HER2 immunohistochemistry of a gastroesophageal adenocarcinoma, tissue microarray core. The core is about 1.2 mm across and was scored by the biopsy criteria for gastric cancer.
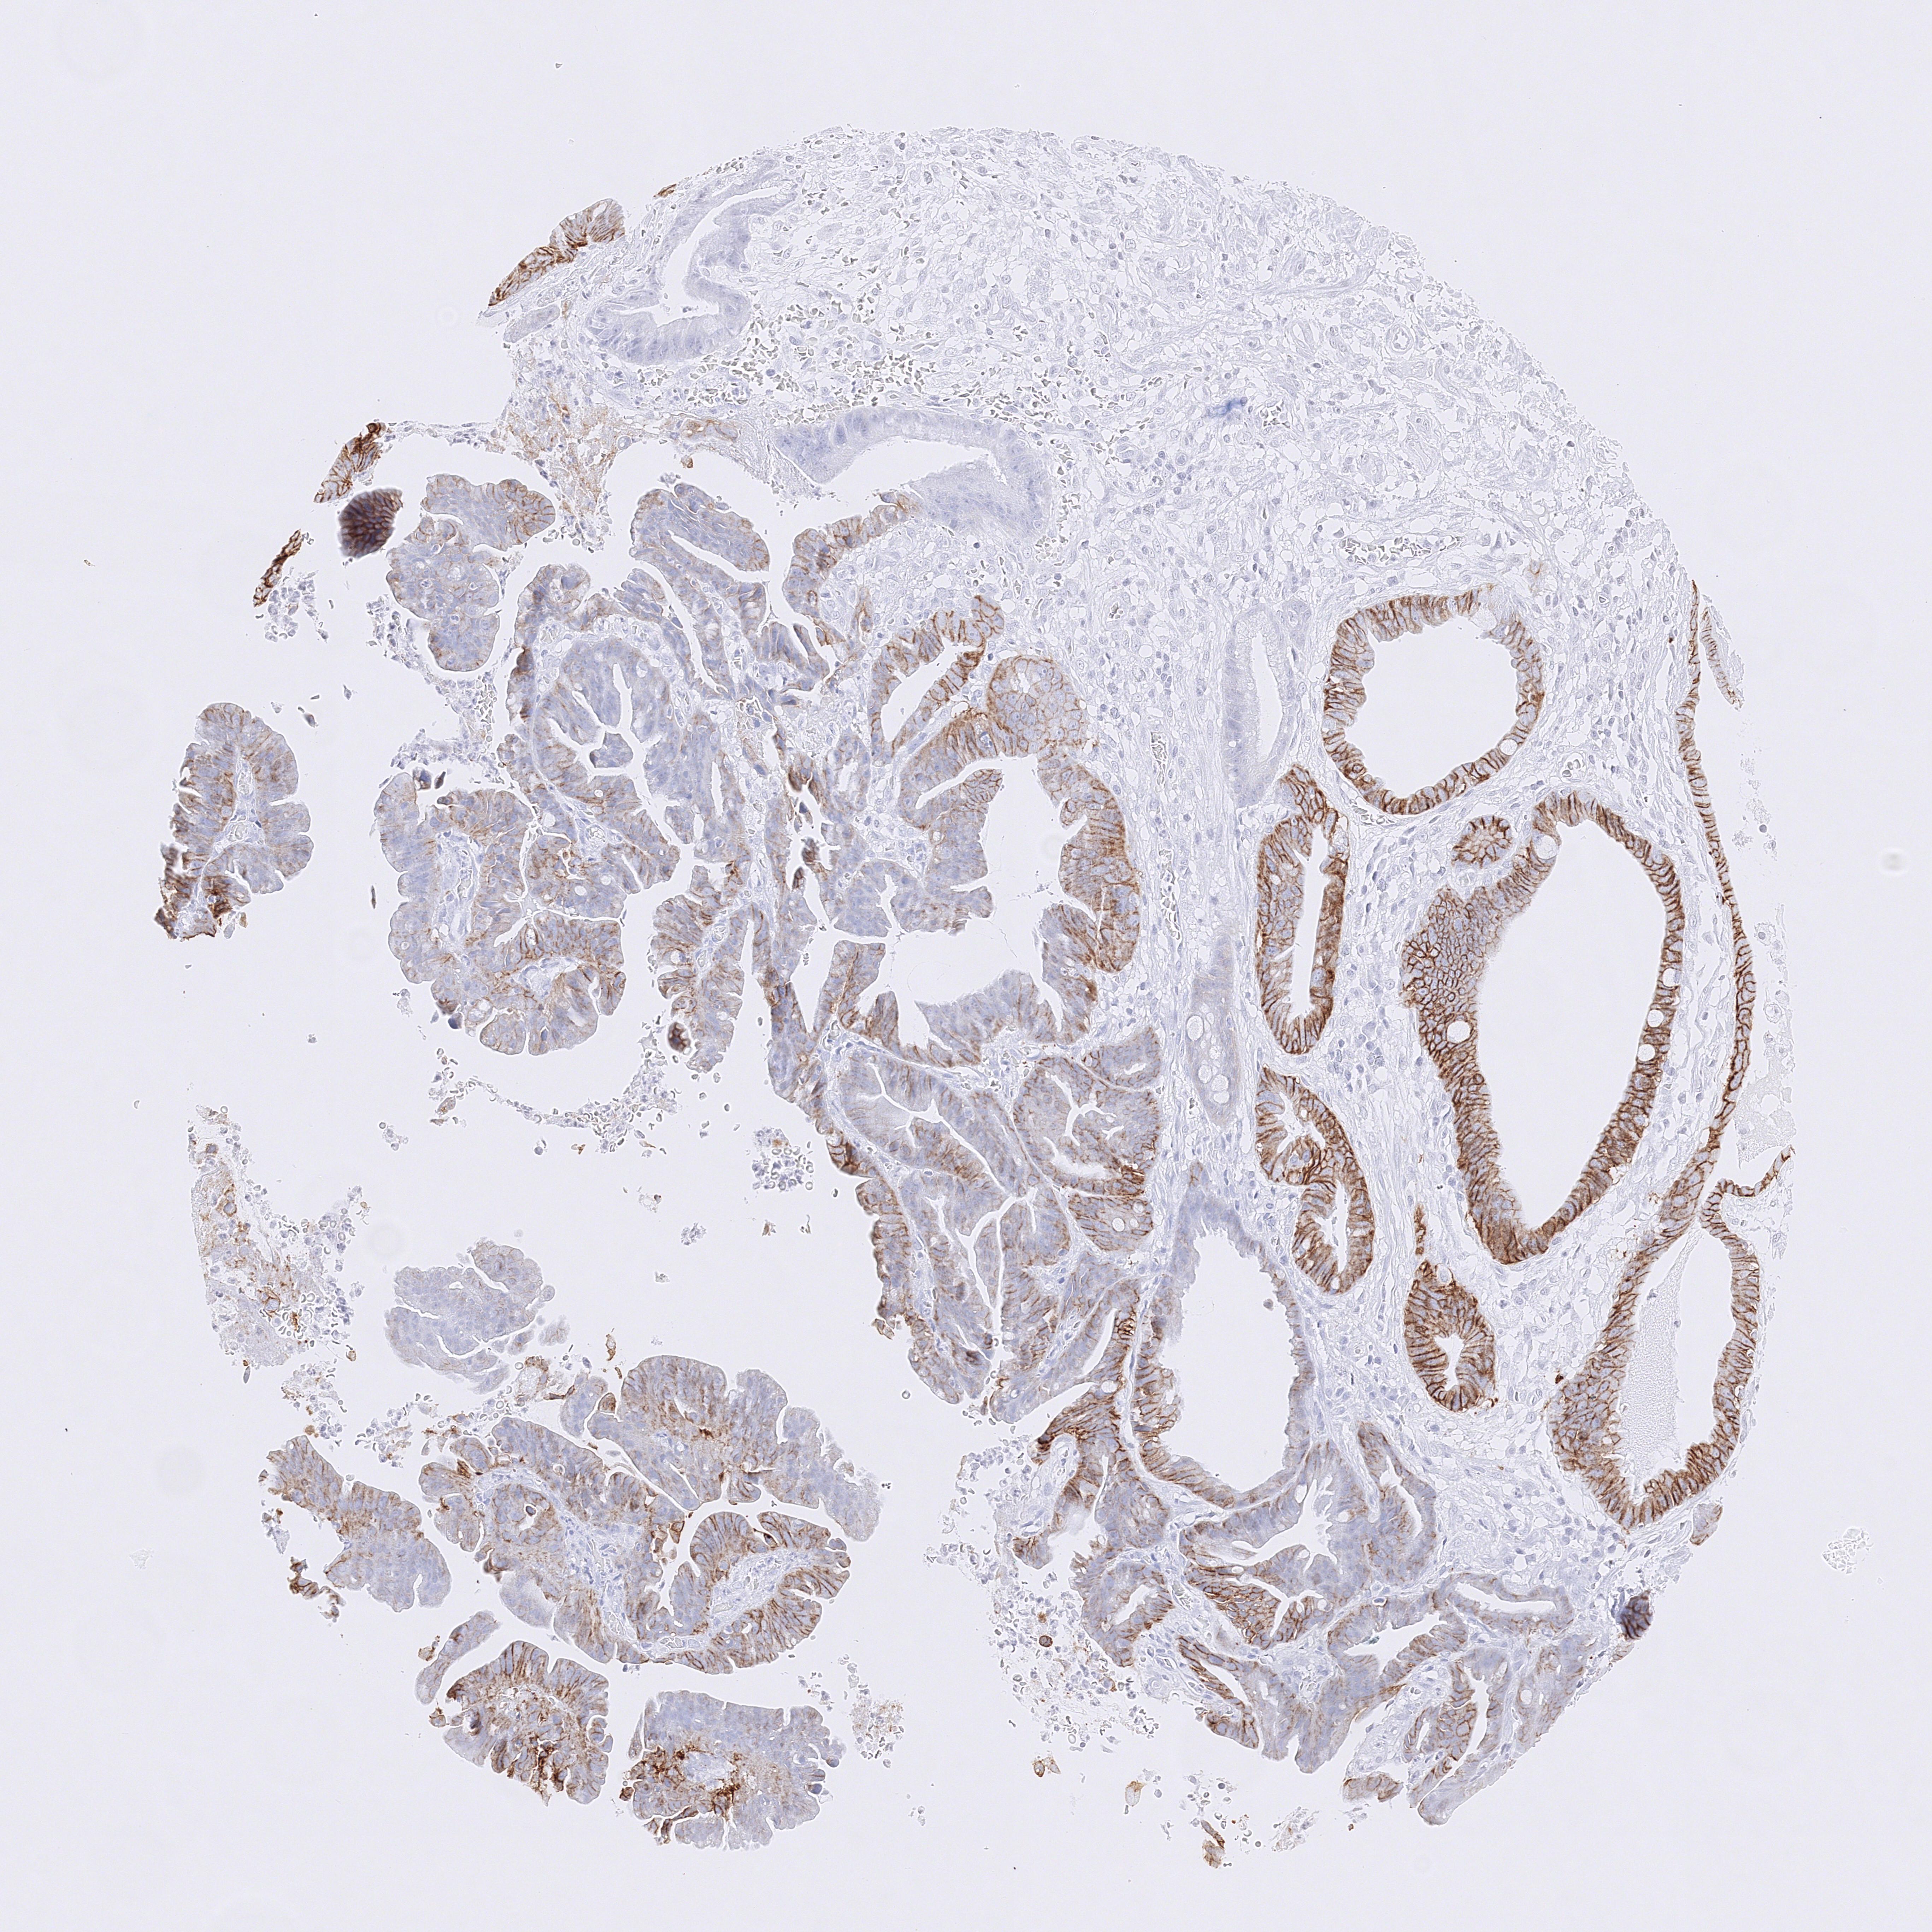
Score 3+, which is positive.